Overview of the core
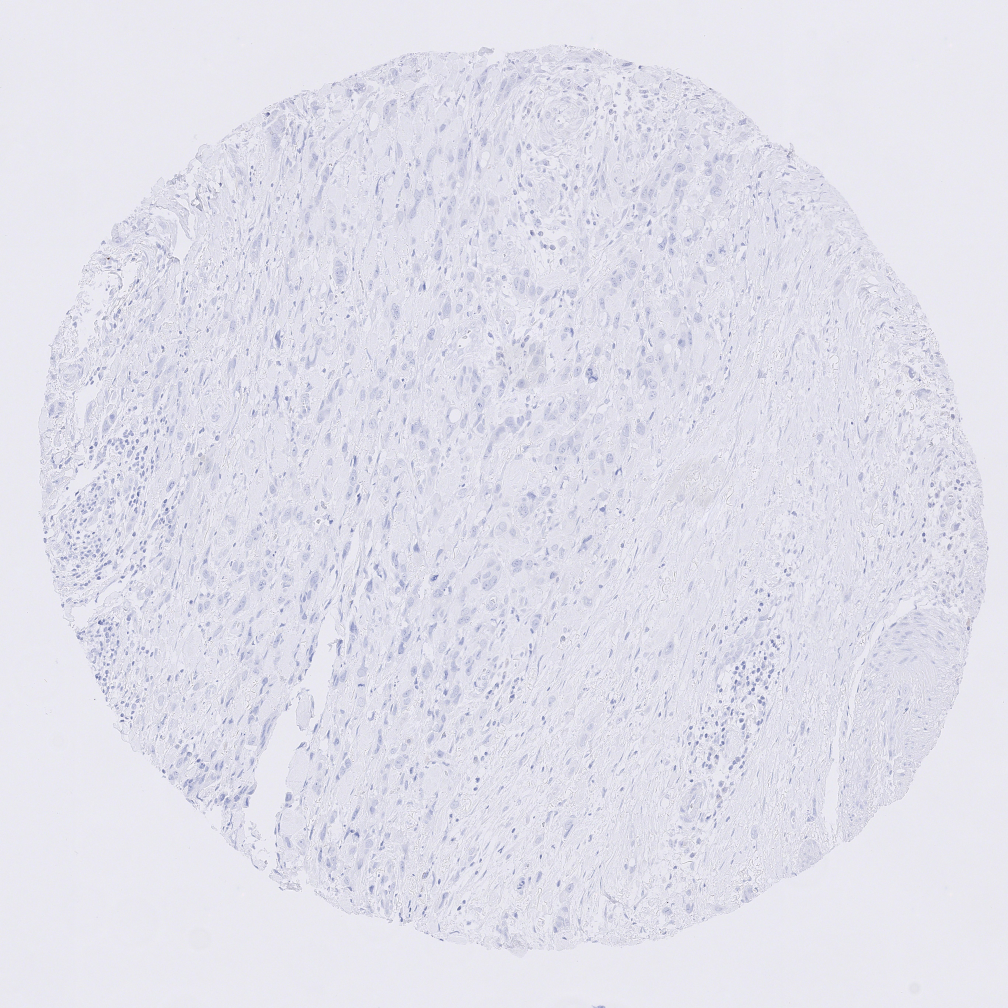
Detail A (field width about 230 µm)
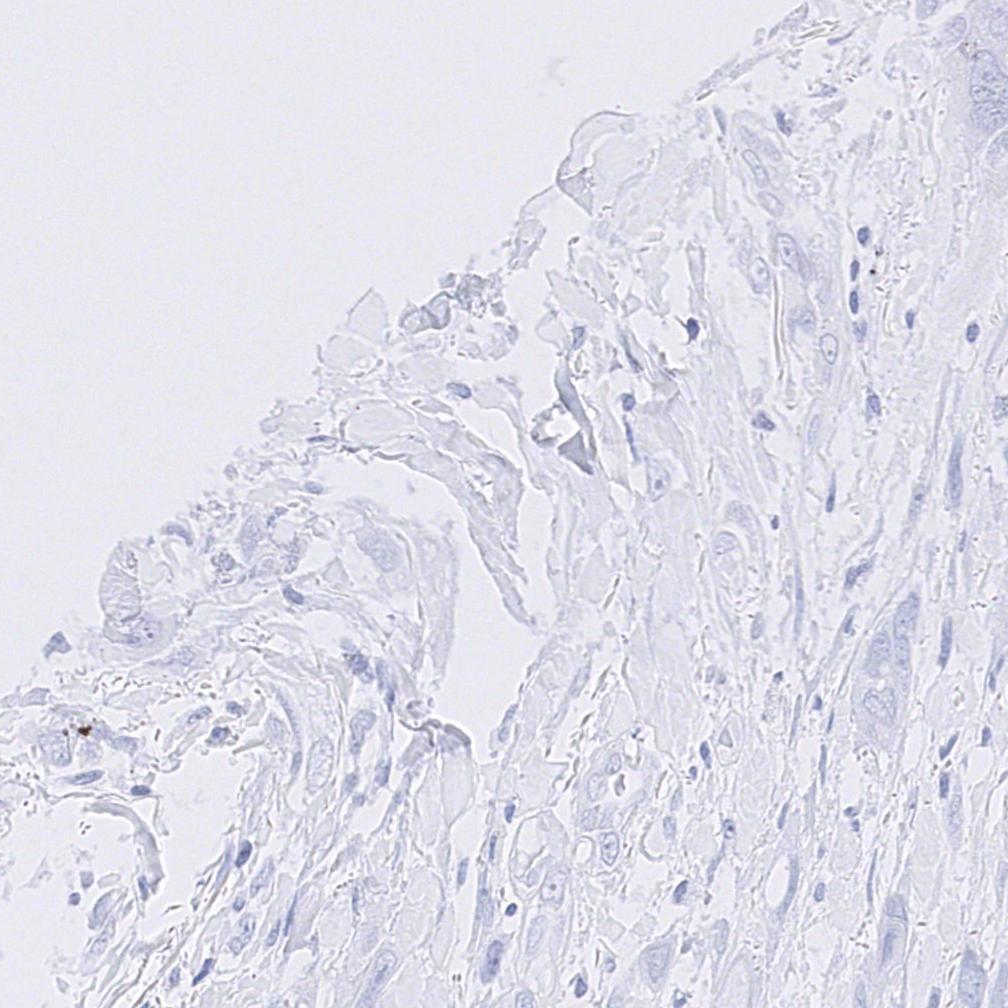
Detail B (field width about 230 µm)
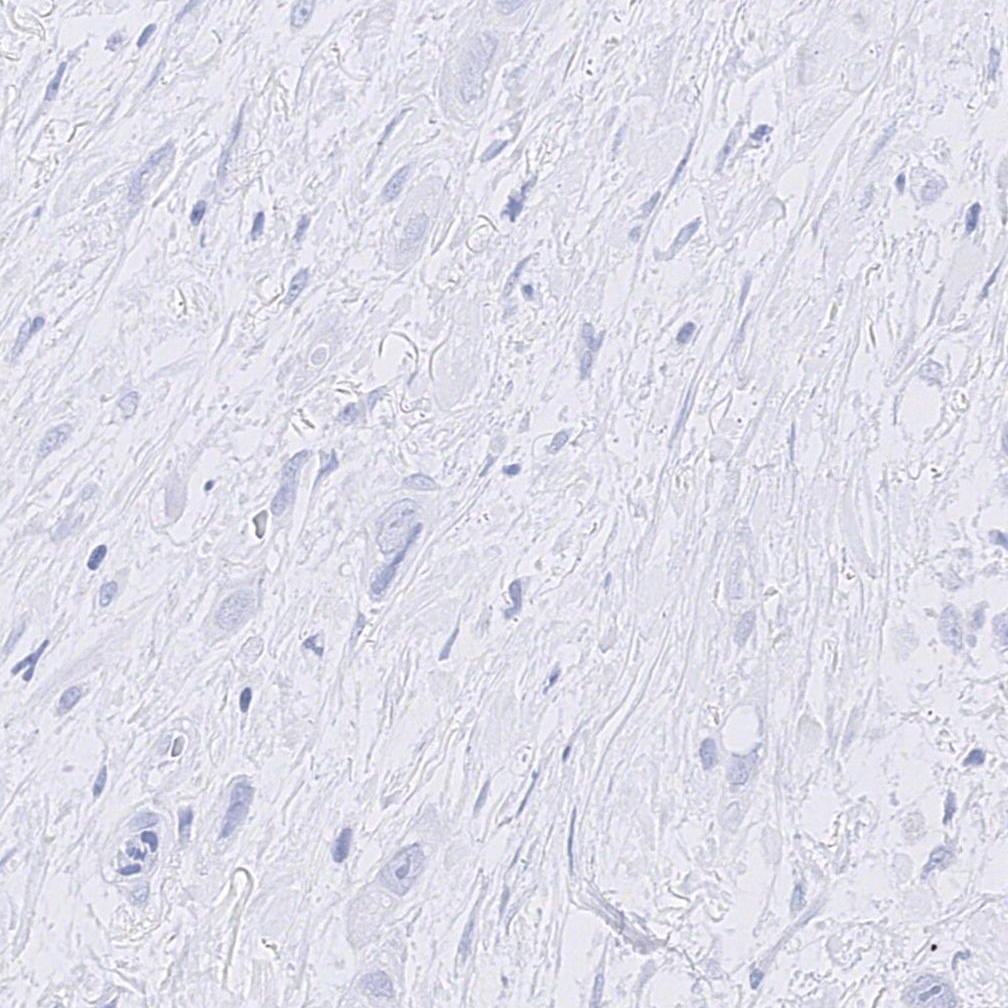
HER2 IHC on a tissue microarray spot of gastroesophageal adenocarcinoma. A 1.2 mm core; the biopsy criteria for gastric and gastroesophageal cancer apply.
HER2 IHC score: 0
Interpretation: negative